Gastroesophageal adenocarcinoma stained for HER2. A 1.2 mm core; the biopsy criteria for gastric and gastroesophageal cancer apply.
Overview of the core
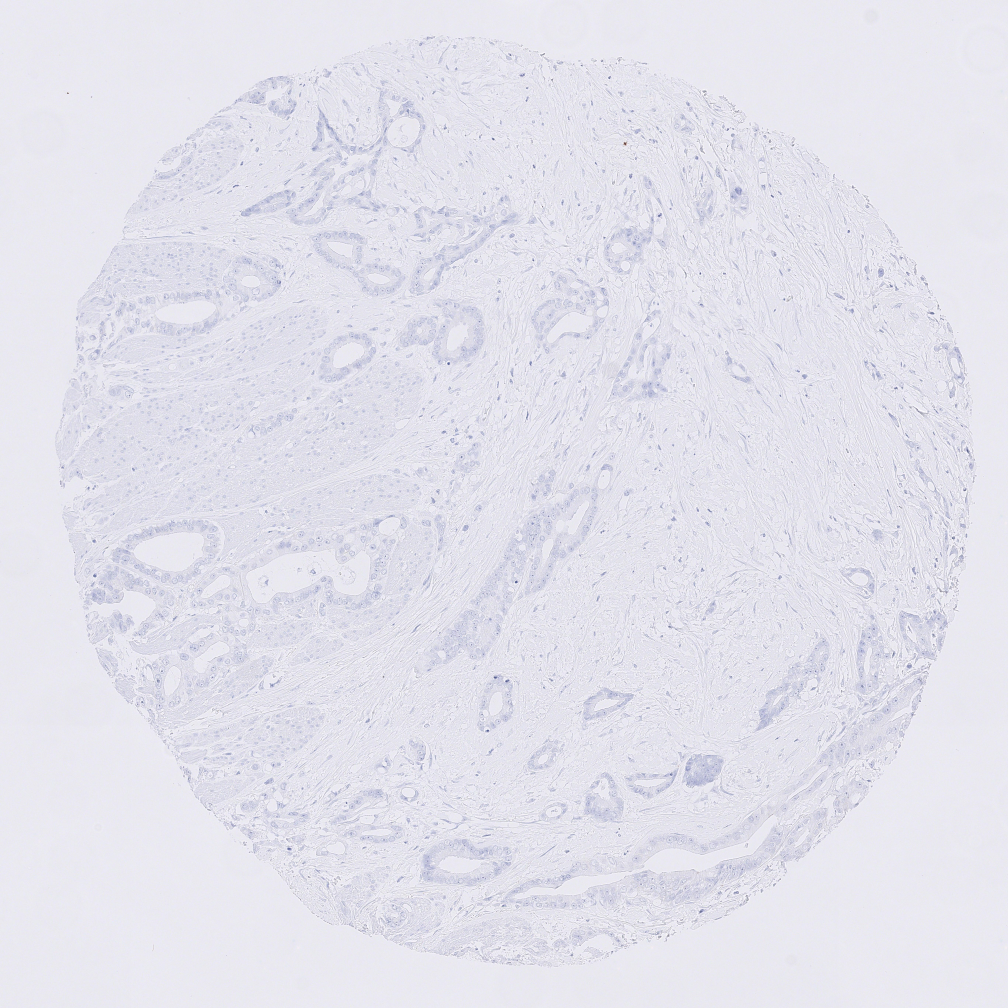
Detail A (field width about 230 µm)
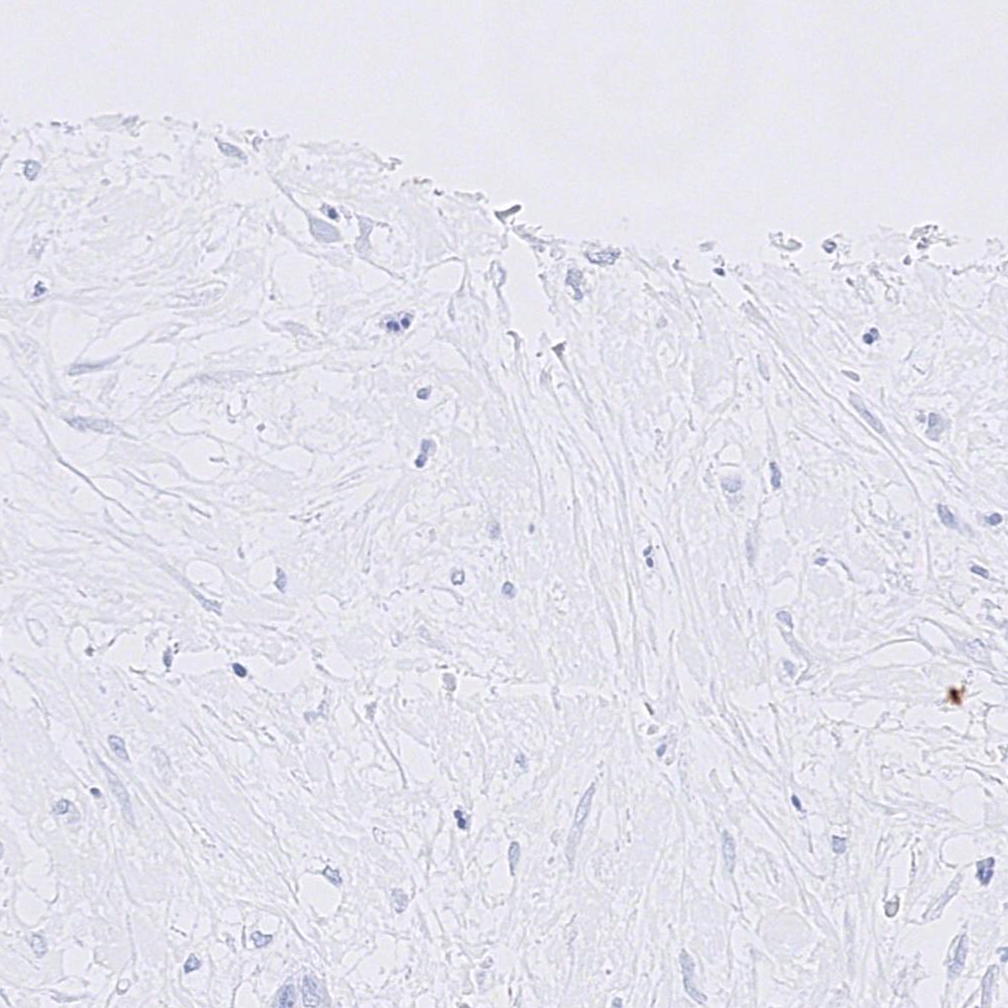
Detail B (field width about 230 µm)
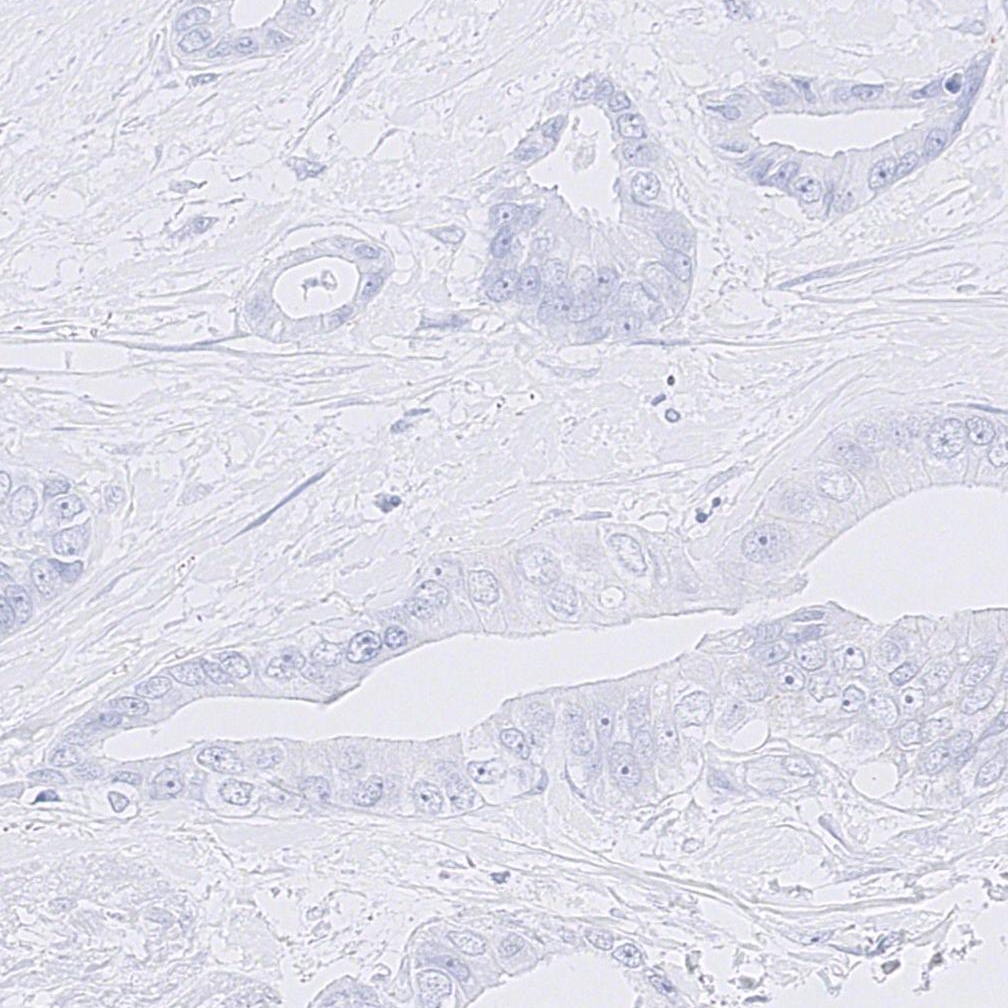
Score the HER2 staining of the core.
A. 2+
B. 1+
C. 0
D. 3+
C. 0